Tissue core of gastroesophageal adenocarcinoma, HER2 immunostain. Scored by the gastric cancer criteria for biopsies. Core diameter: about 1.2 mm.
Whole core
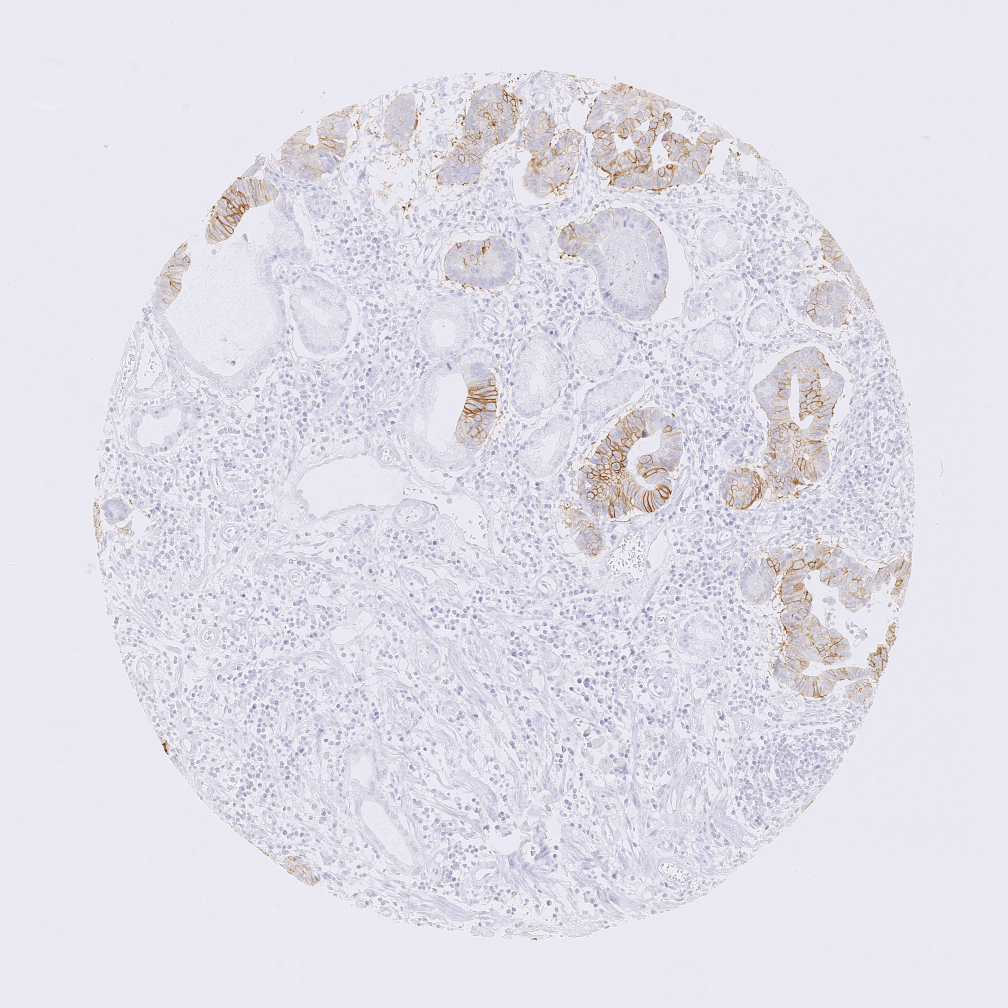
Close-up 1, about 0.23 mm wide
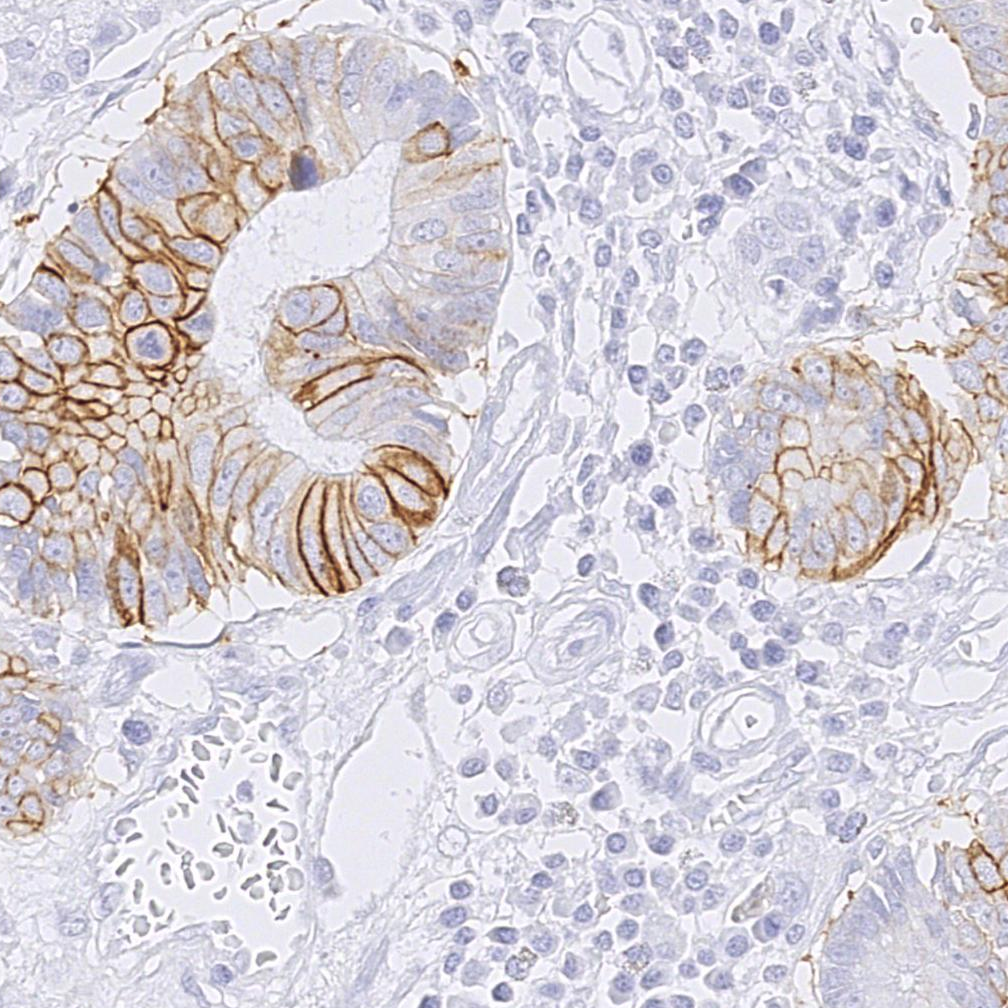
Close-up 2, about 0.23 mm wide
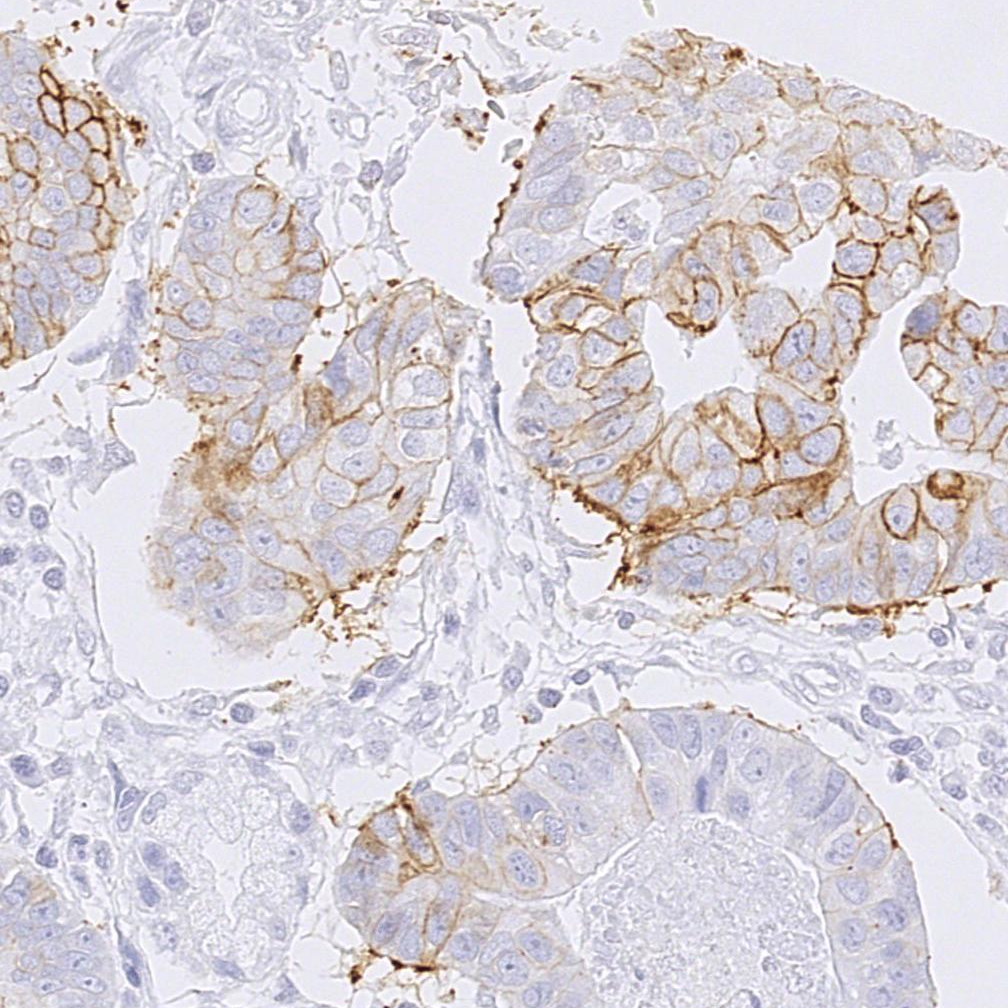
IHC score: 3+ (positive).